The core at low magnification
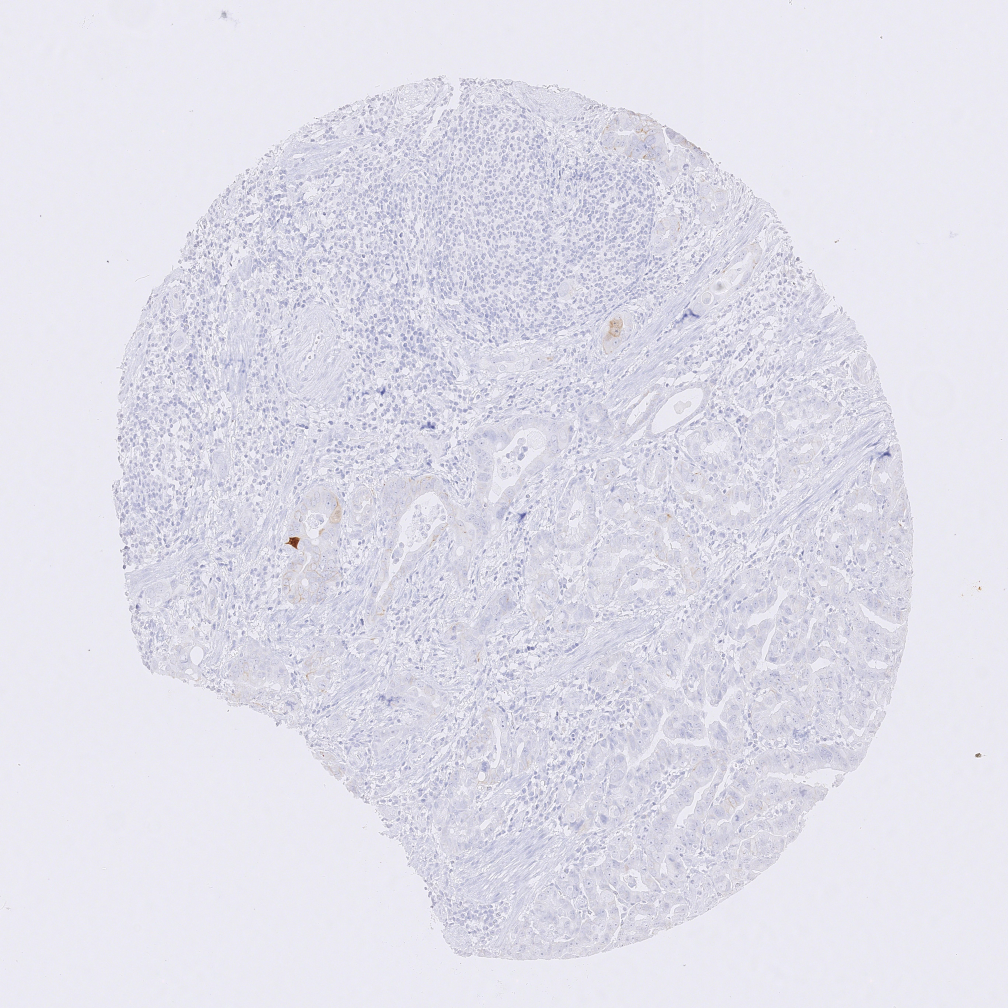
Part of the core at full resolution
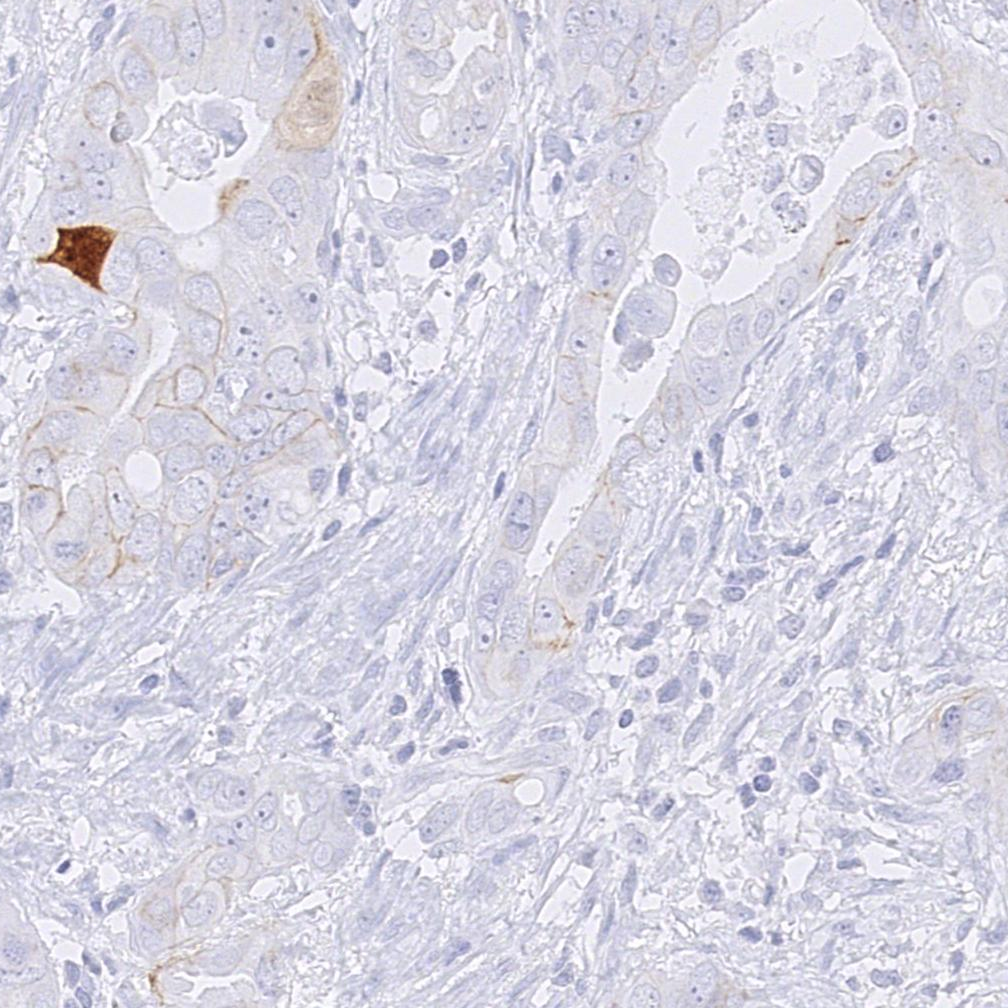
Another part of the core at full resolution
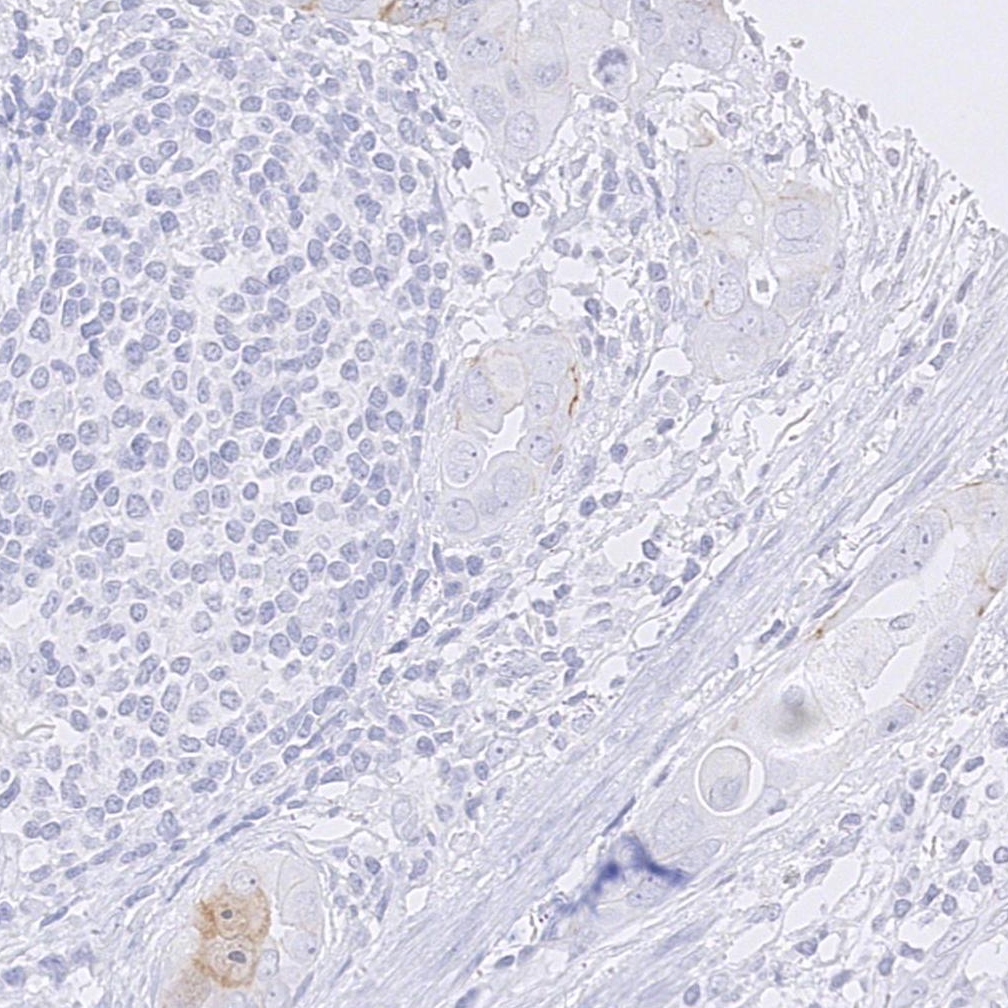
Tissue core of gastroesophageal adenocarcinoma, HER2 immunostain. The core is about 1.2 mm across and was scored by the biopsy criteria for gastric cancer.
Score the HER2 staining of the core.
HER2 IHC score: 0 (negative).